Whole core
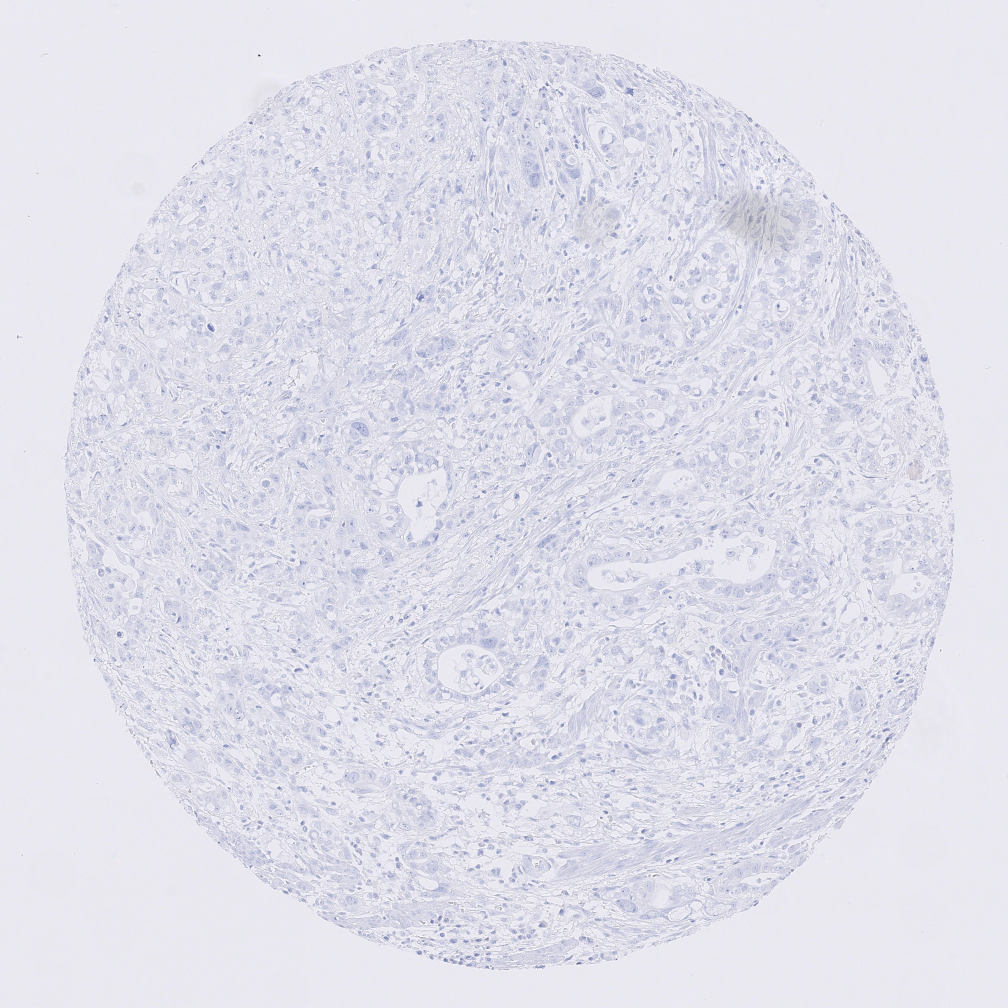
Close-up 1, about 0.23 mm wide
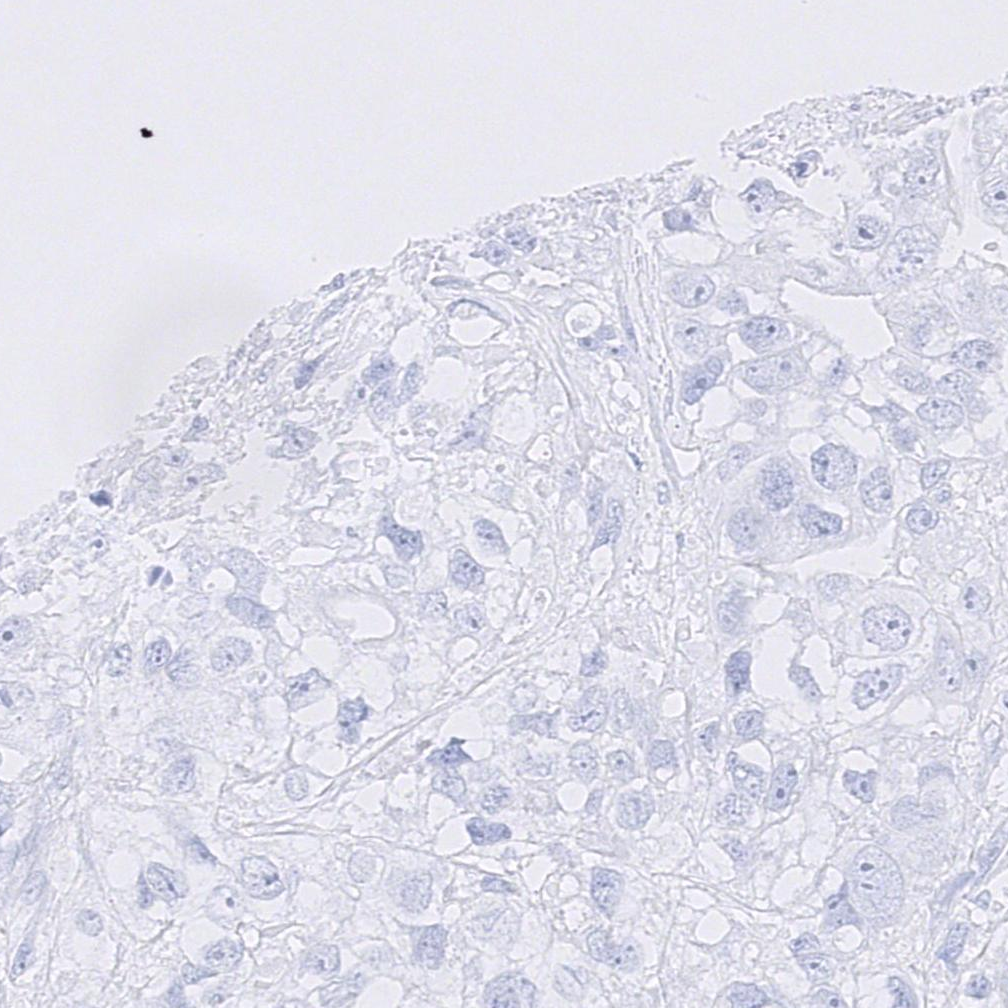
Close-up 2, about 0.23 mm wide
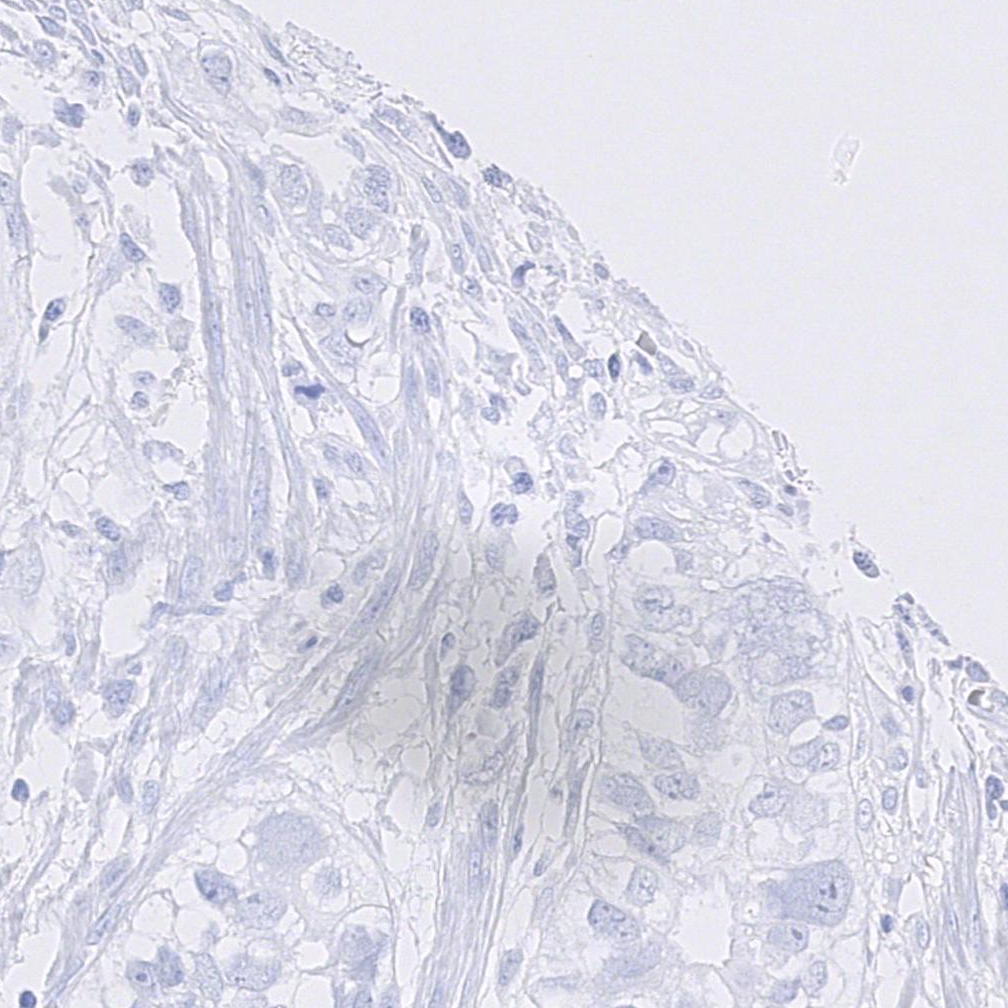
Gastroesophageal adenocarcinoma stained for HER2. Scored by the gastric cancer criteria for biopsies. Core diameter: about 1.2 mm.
IHC score: 0
Interpretation: negative